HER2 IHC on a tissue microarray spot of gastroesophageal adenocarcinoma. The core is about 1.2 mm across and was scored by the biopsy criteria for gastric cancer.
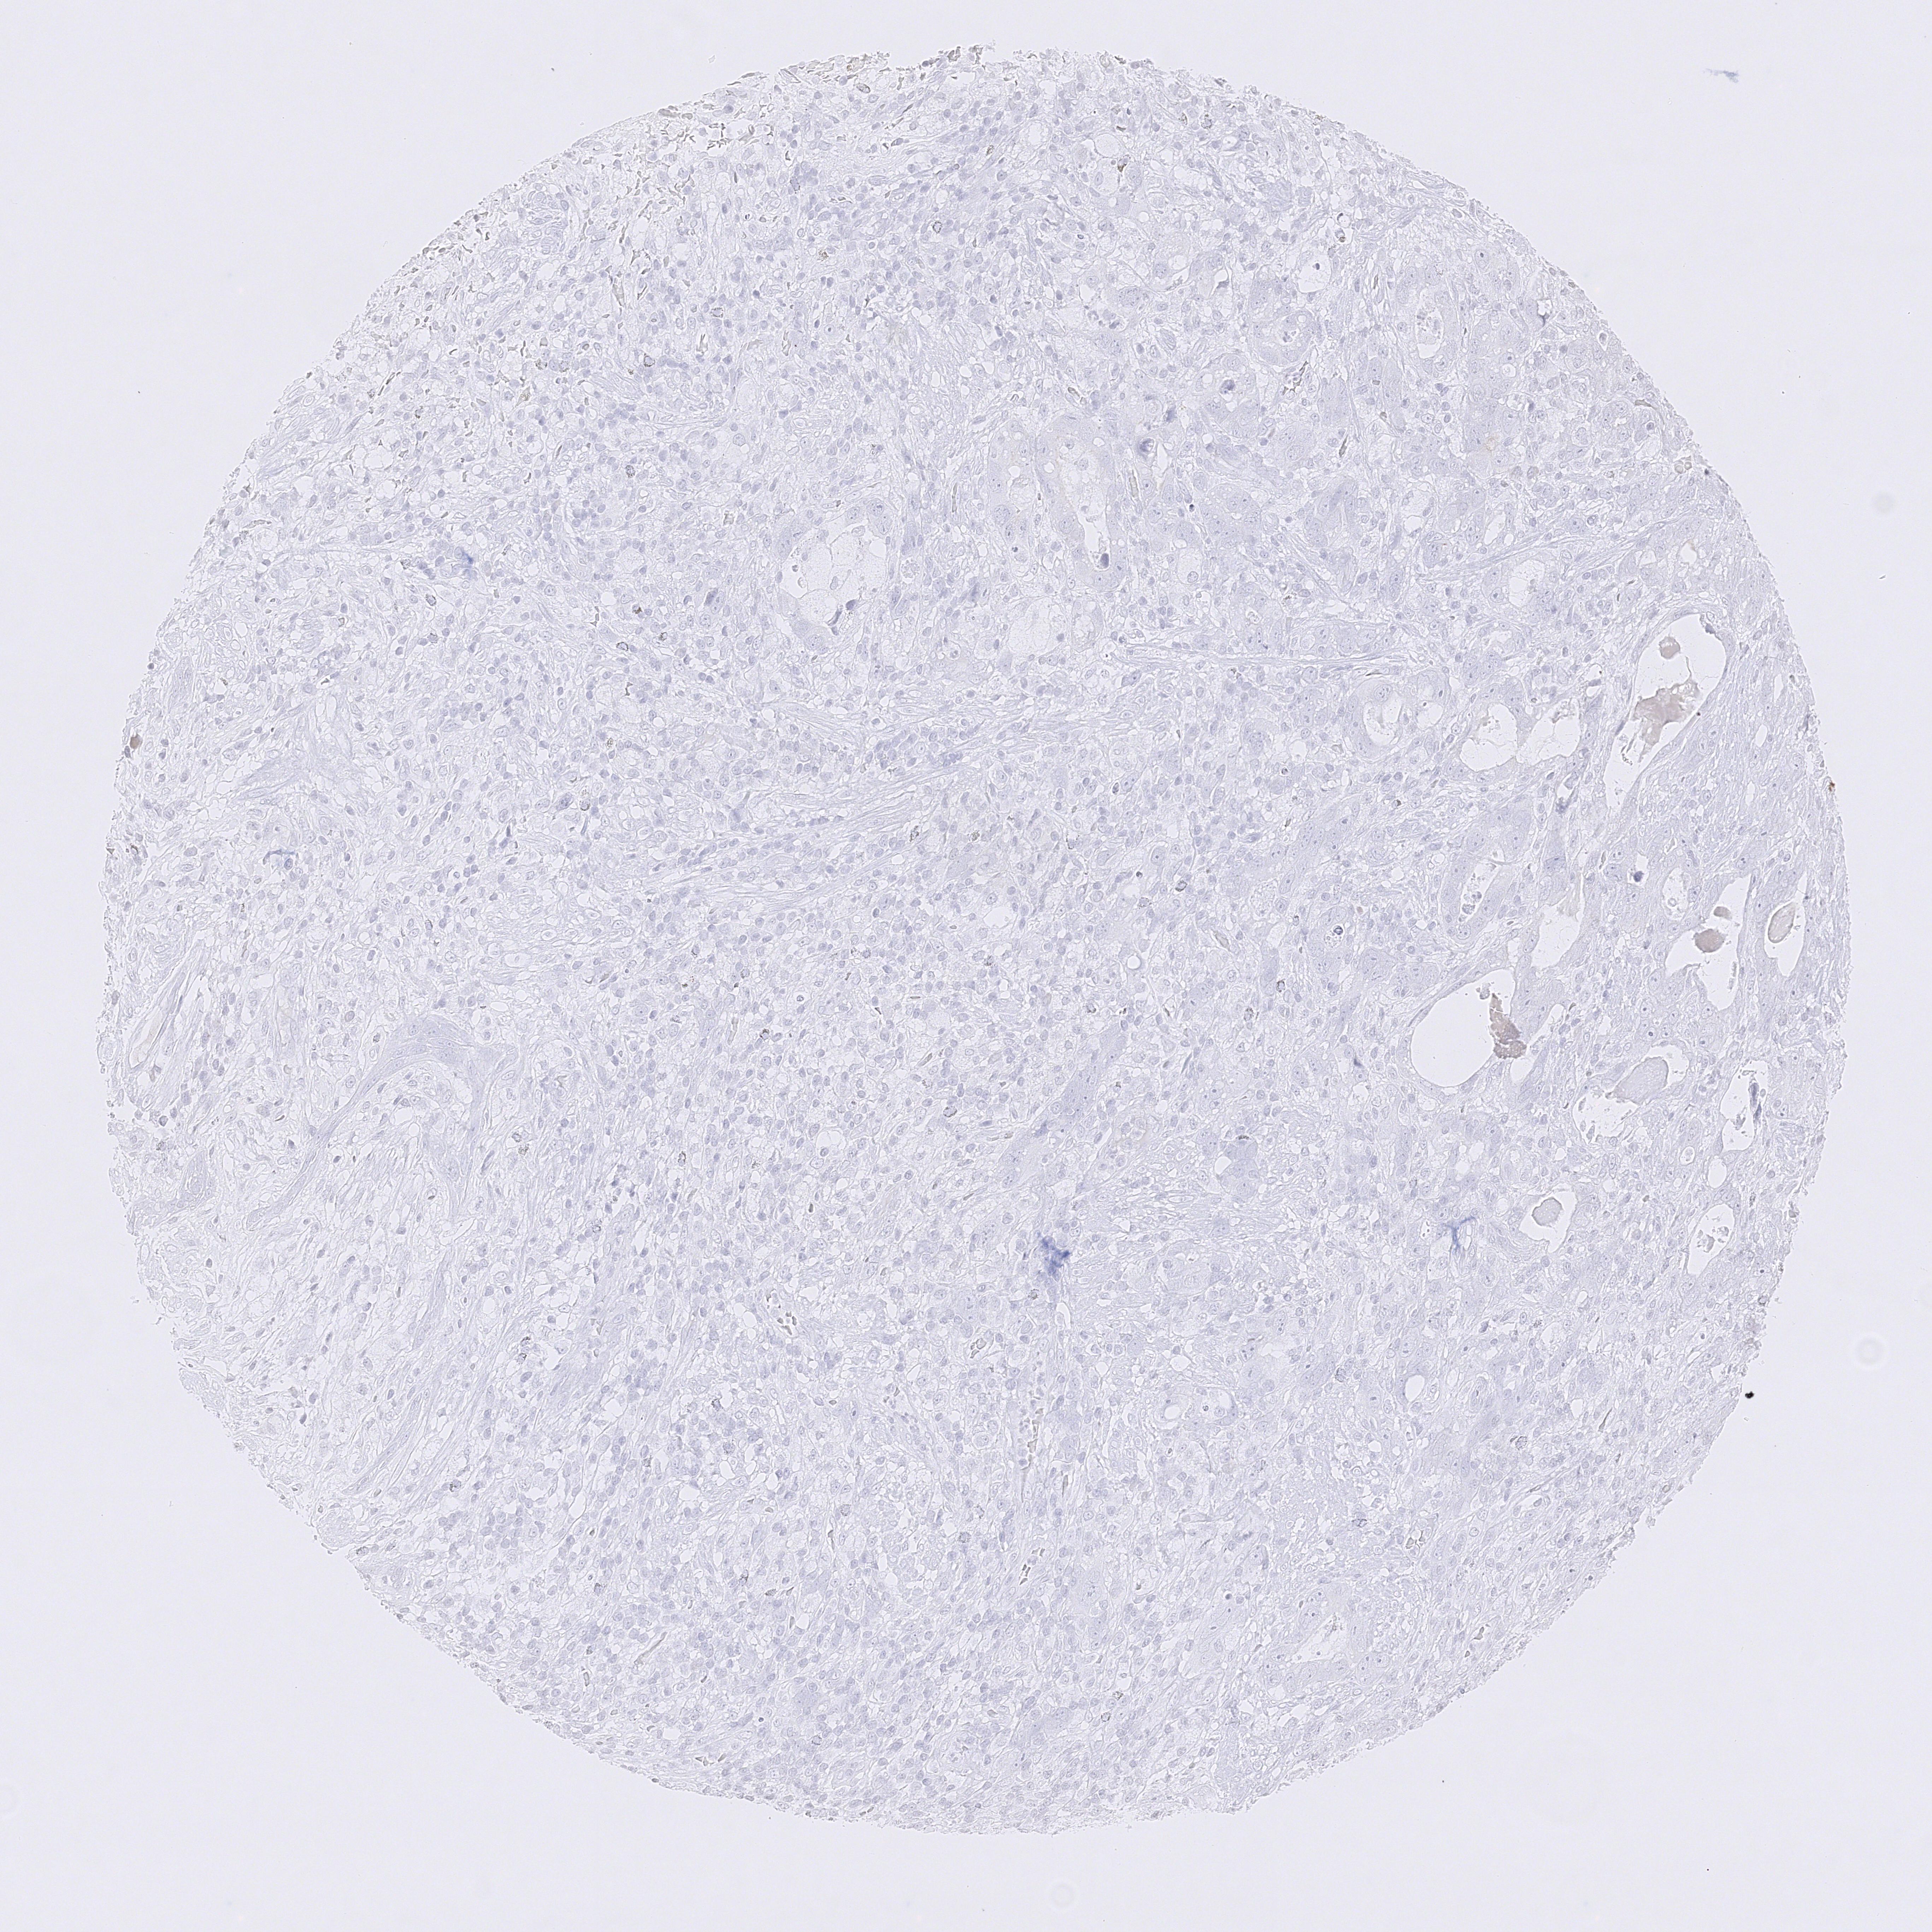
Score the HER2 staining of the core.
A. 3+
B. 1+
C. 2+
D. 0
D. 0